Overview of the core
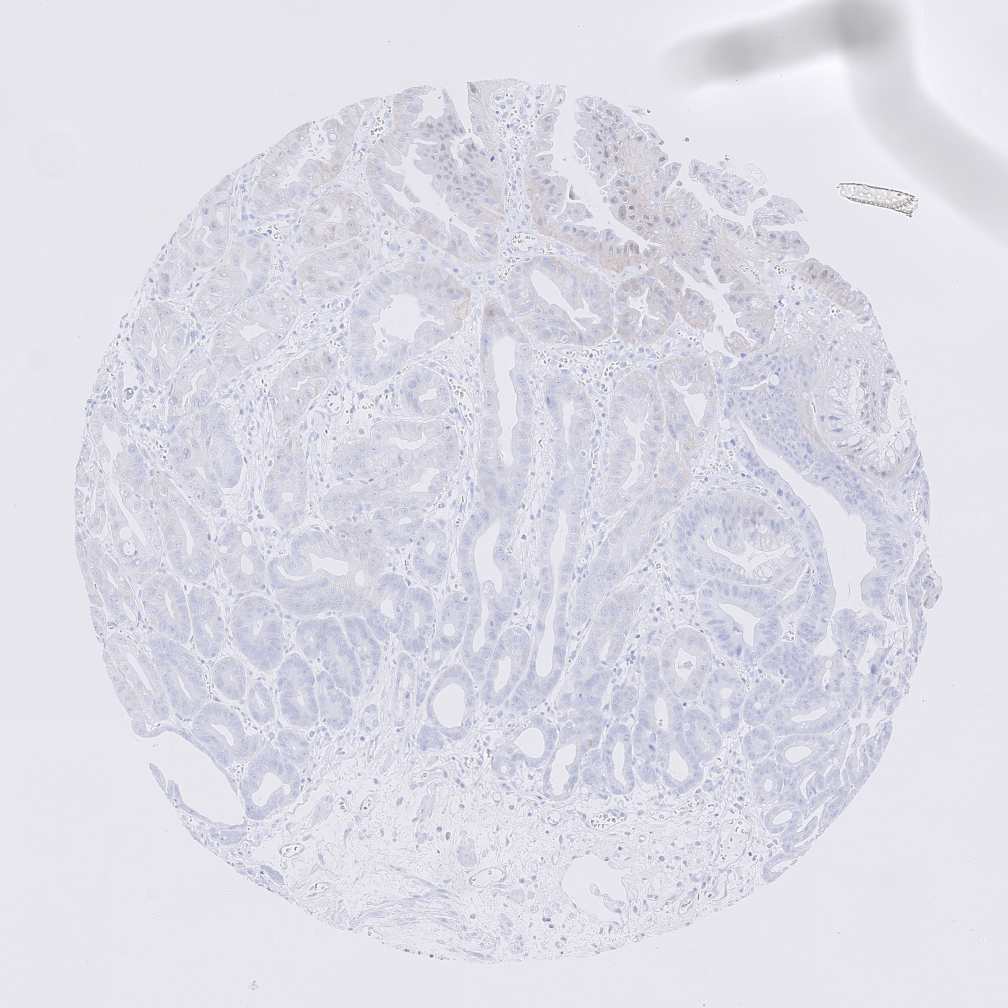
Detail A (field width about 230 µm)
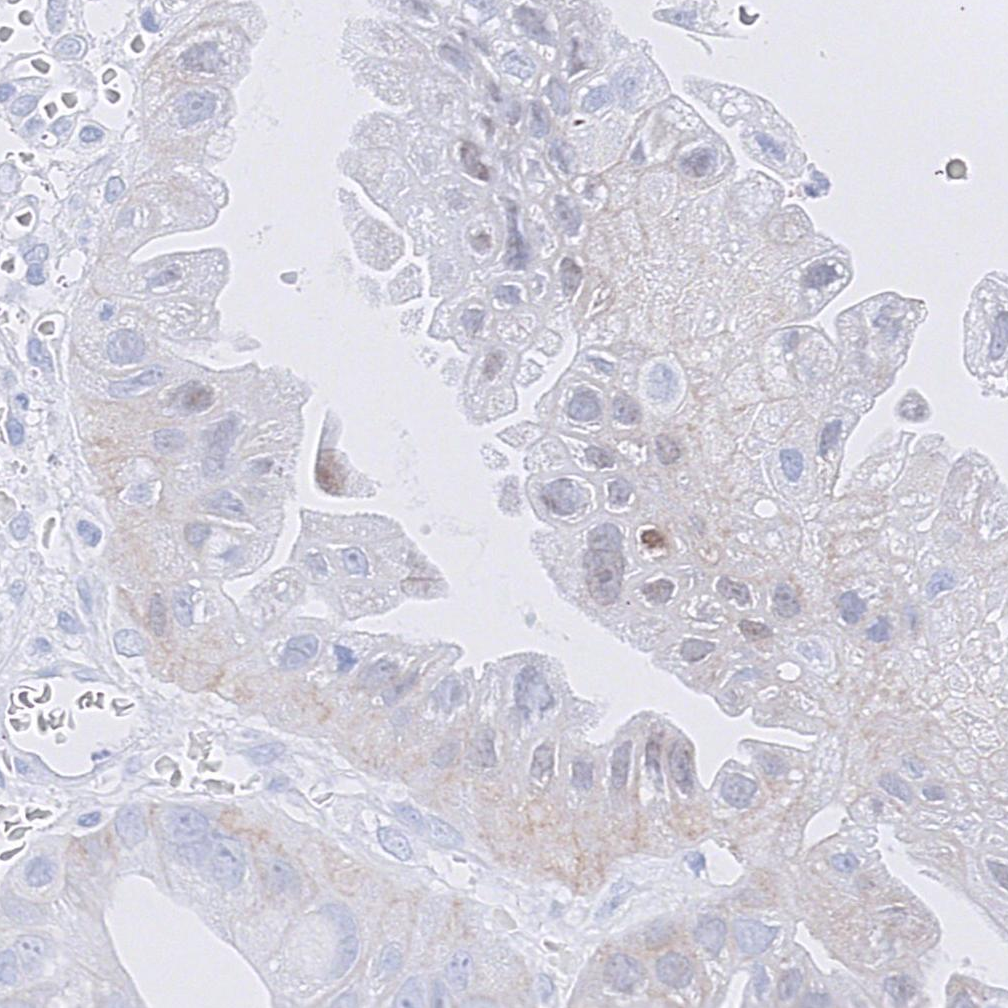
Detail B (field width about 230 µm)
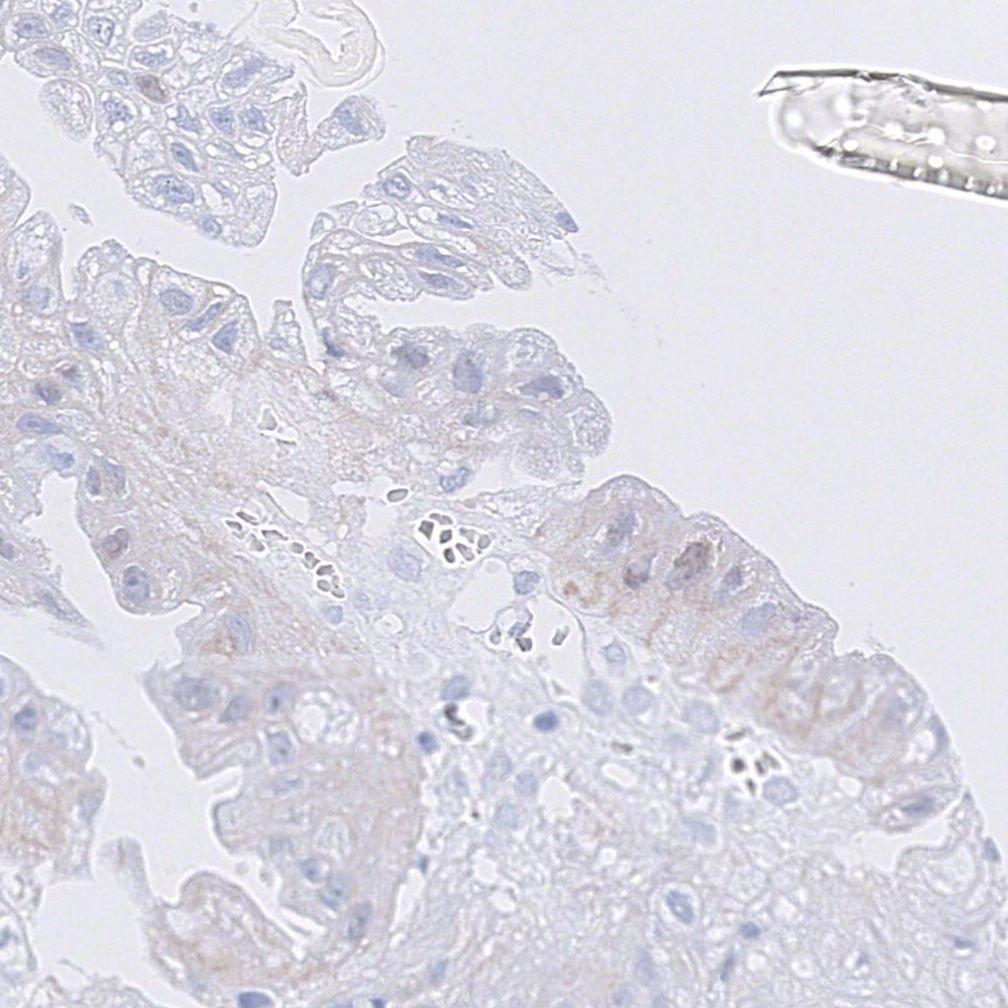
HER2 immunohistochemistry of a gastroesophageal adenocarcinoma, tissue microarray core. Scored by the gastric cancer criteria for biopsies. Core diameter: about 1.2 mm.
IHC score 2+, equivocal.
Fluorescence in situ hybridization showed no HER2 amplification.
The final HER2 status is negative.